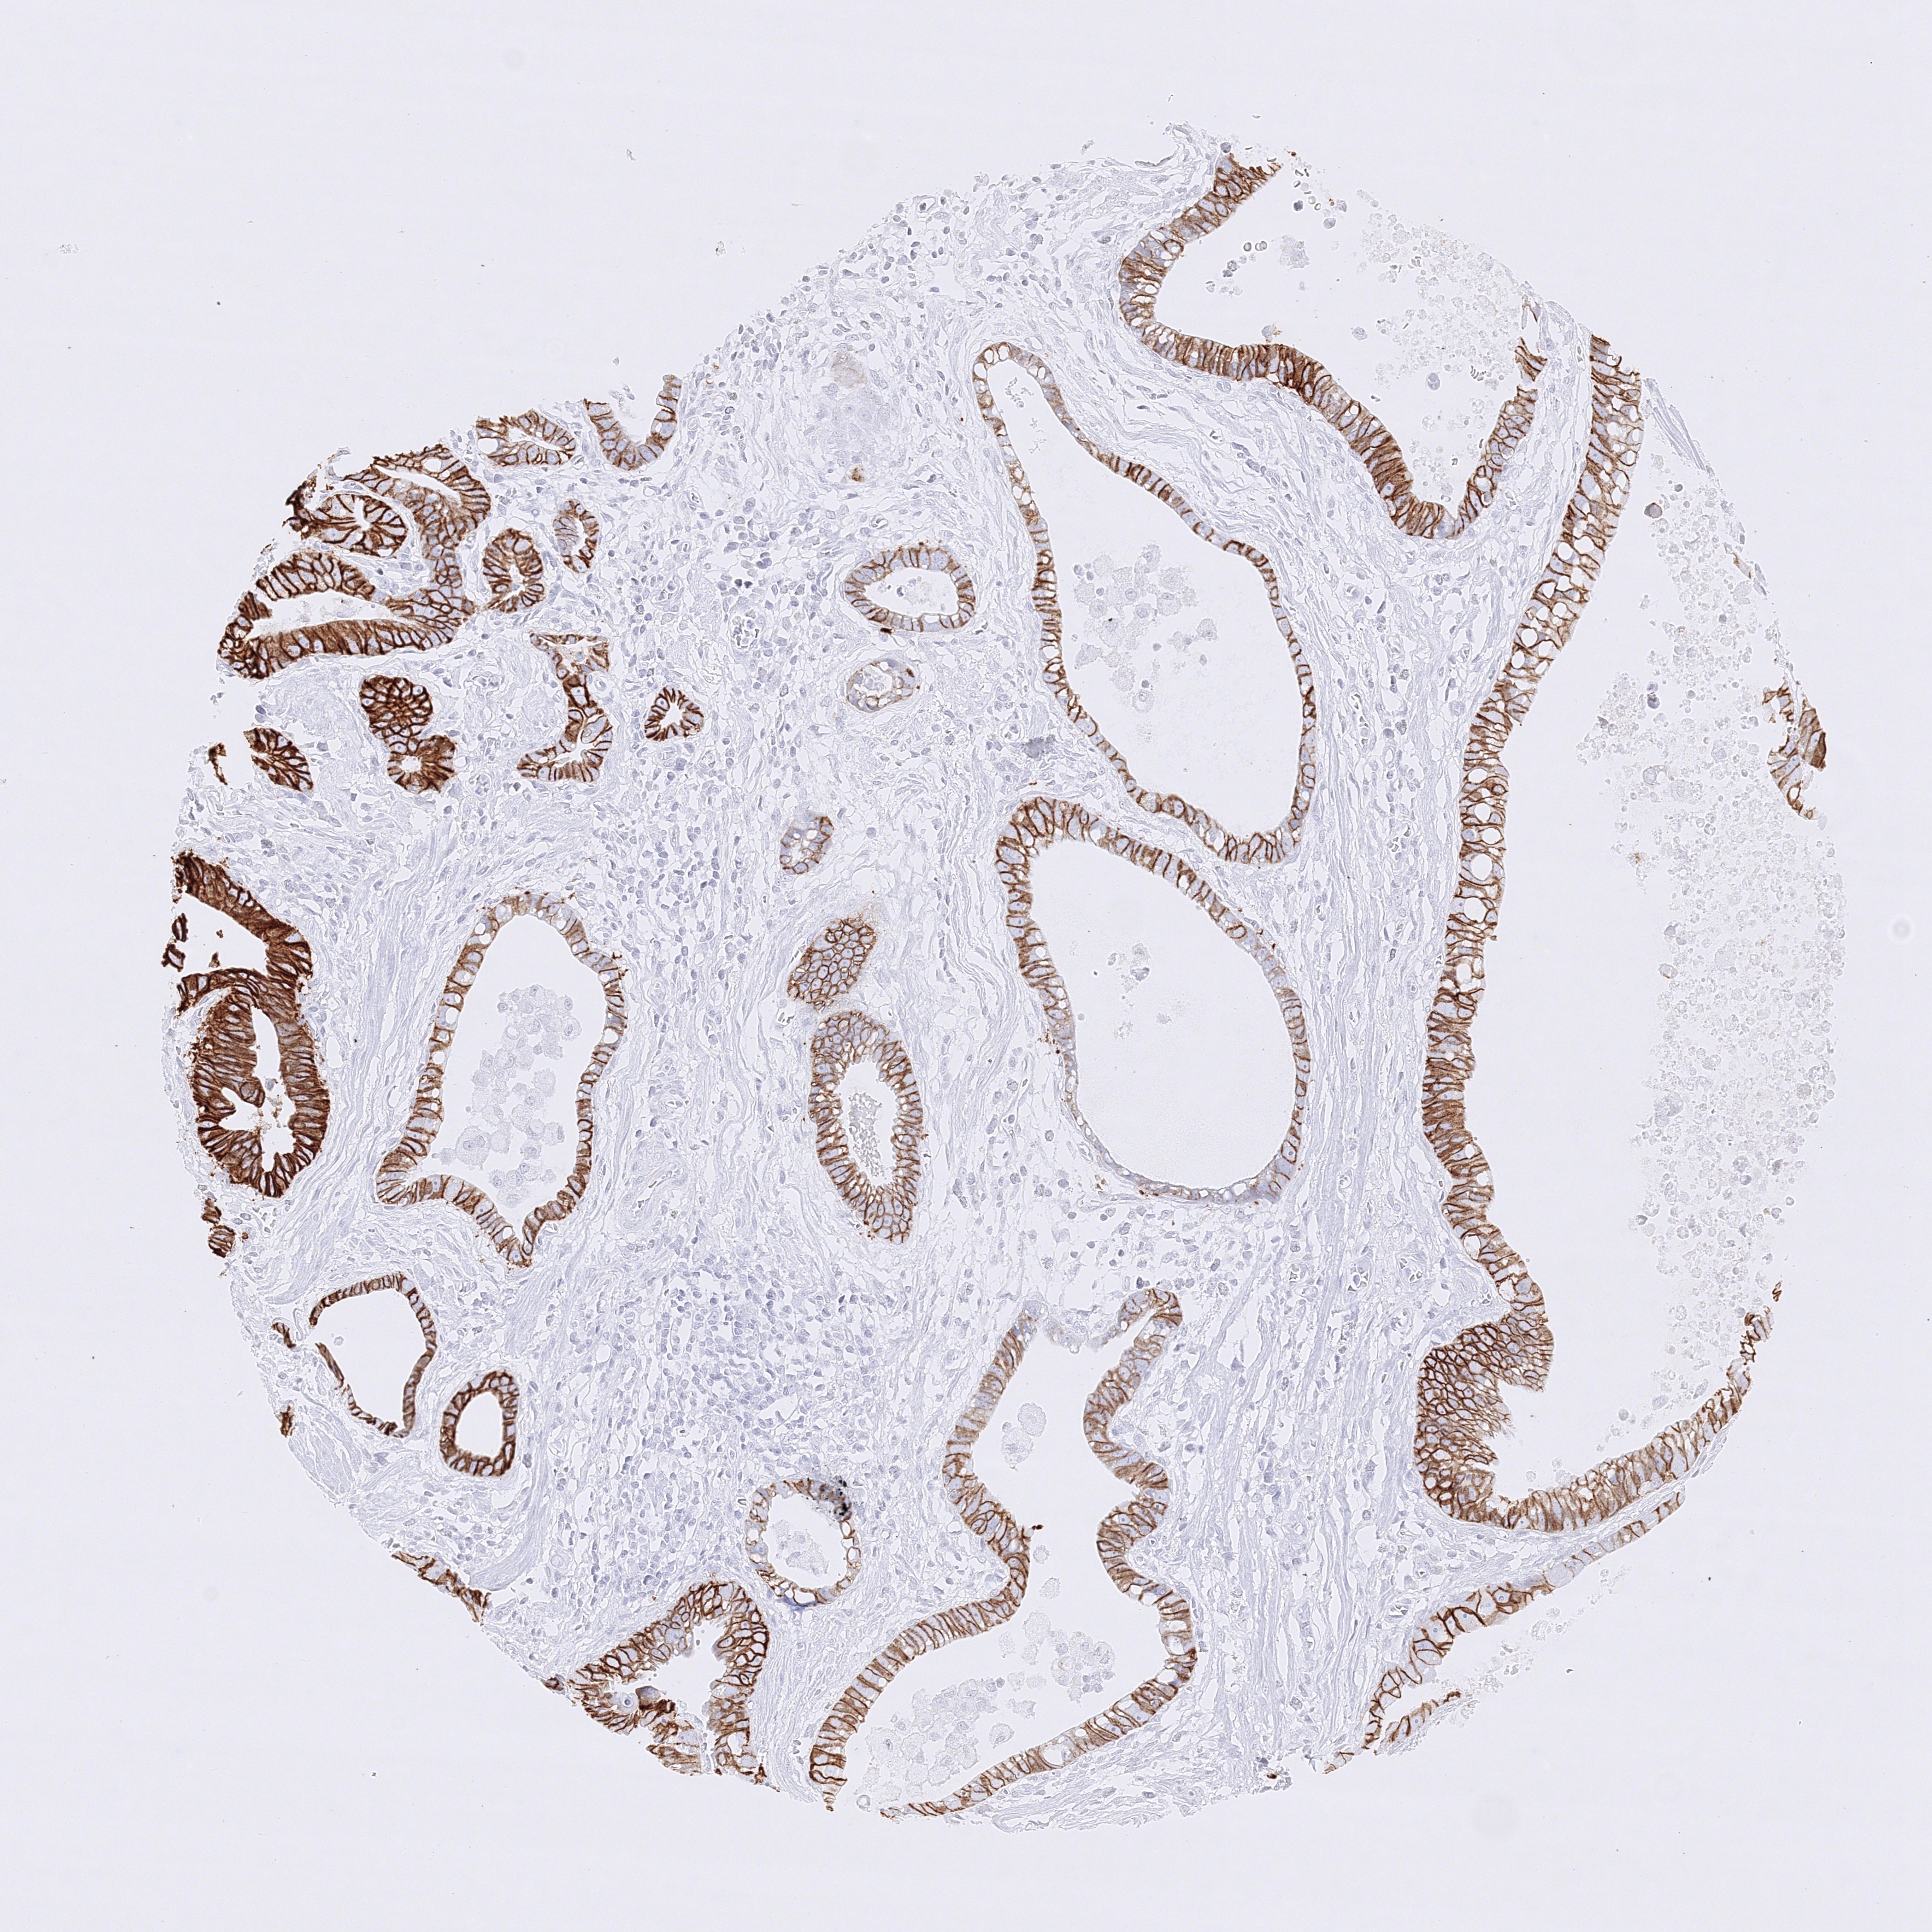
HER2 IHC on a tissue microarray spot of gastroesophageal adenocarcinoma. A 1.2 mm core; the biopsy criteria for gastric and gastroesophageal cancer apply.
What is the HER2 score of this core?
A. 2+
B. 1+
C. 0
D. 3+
D. 3+